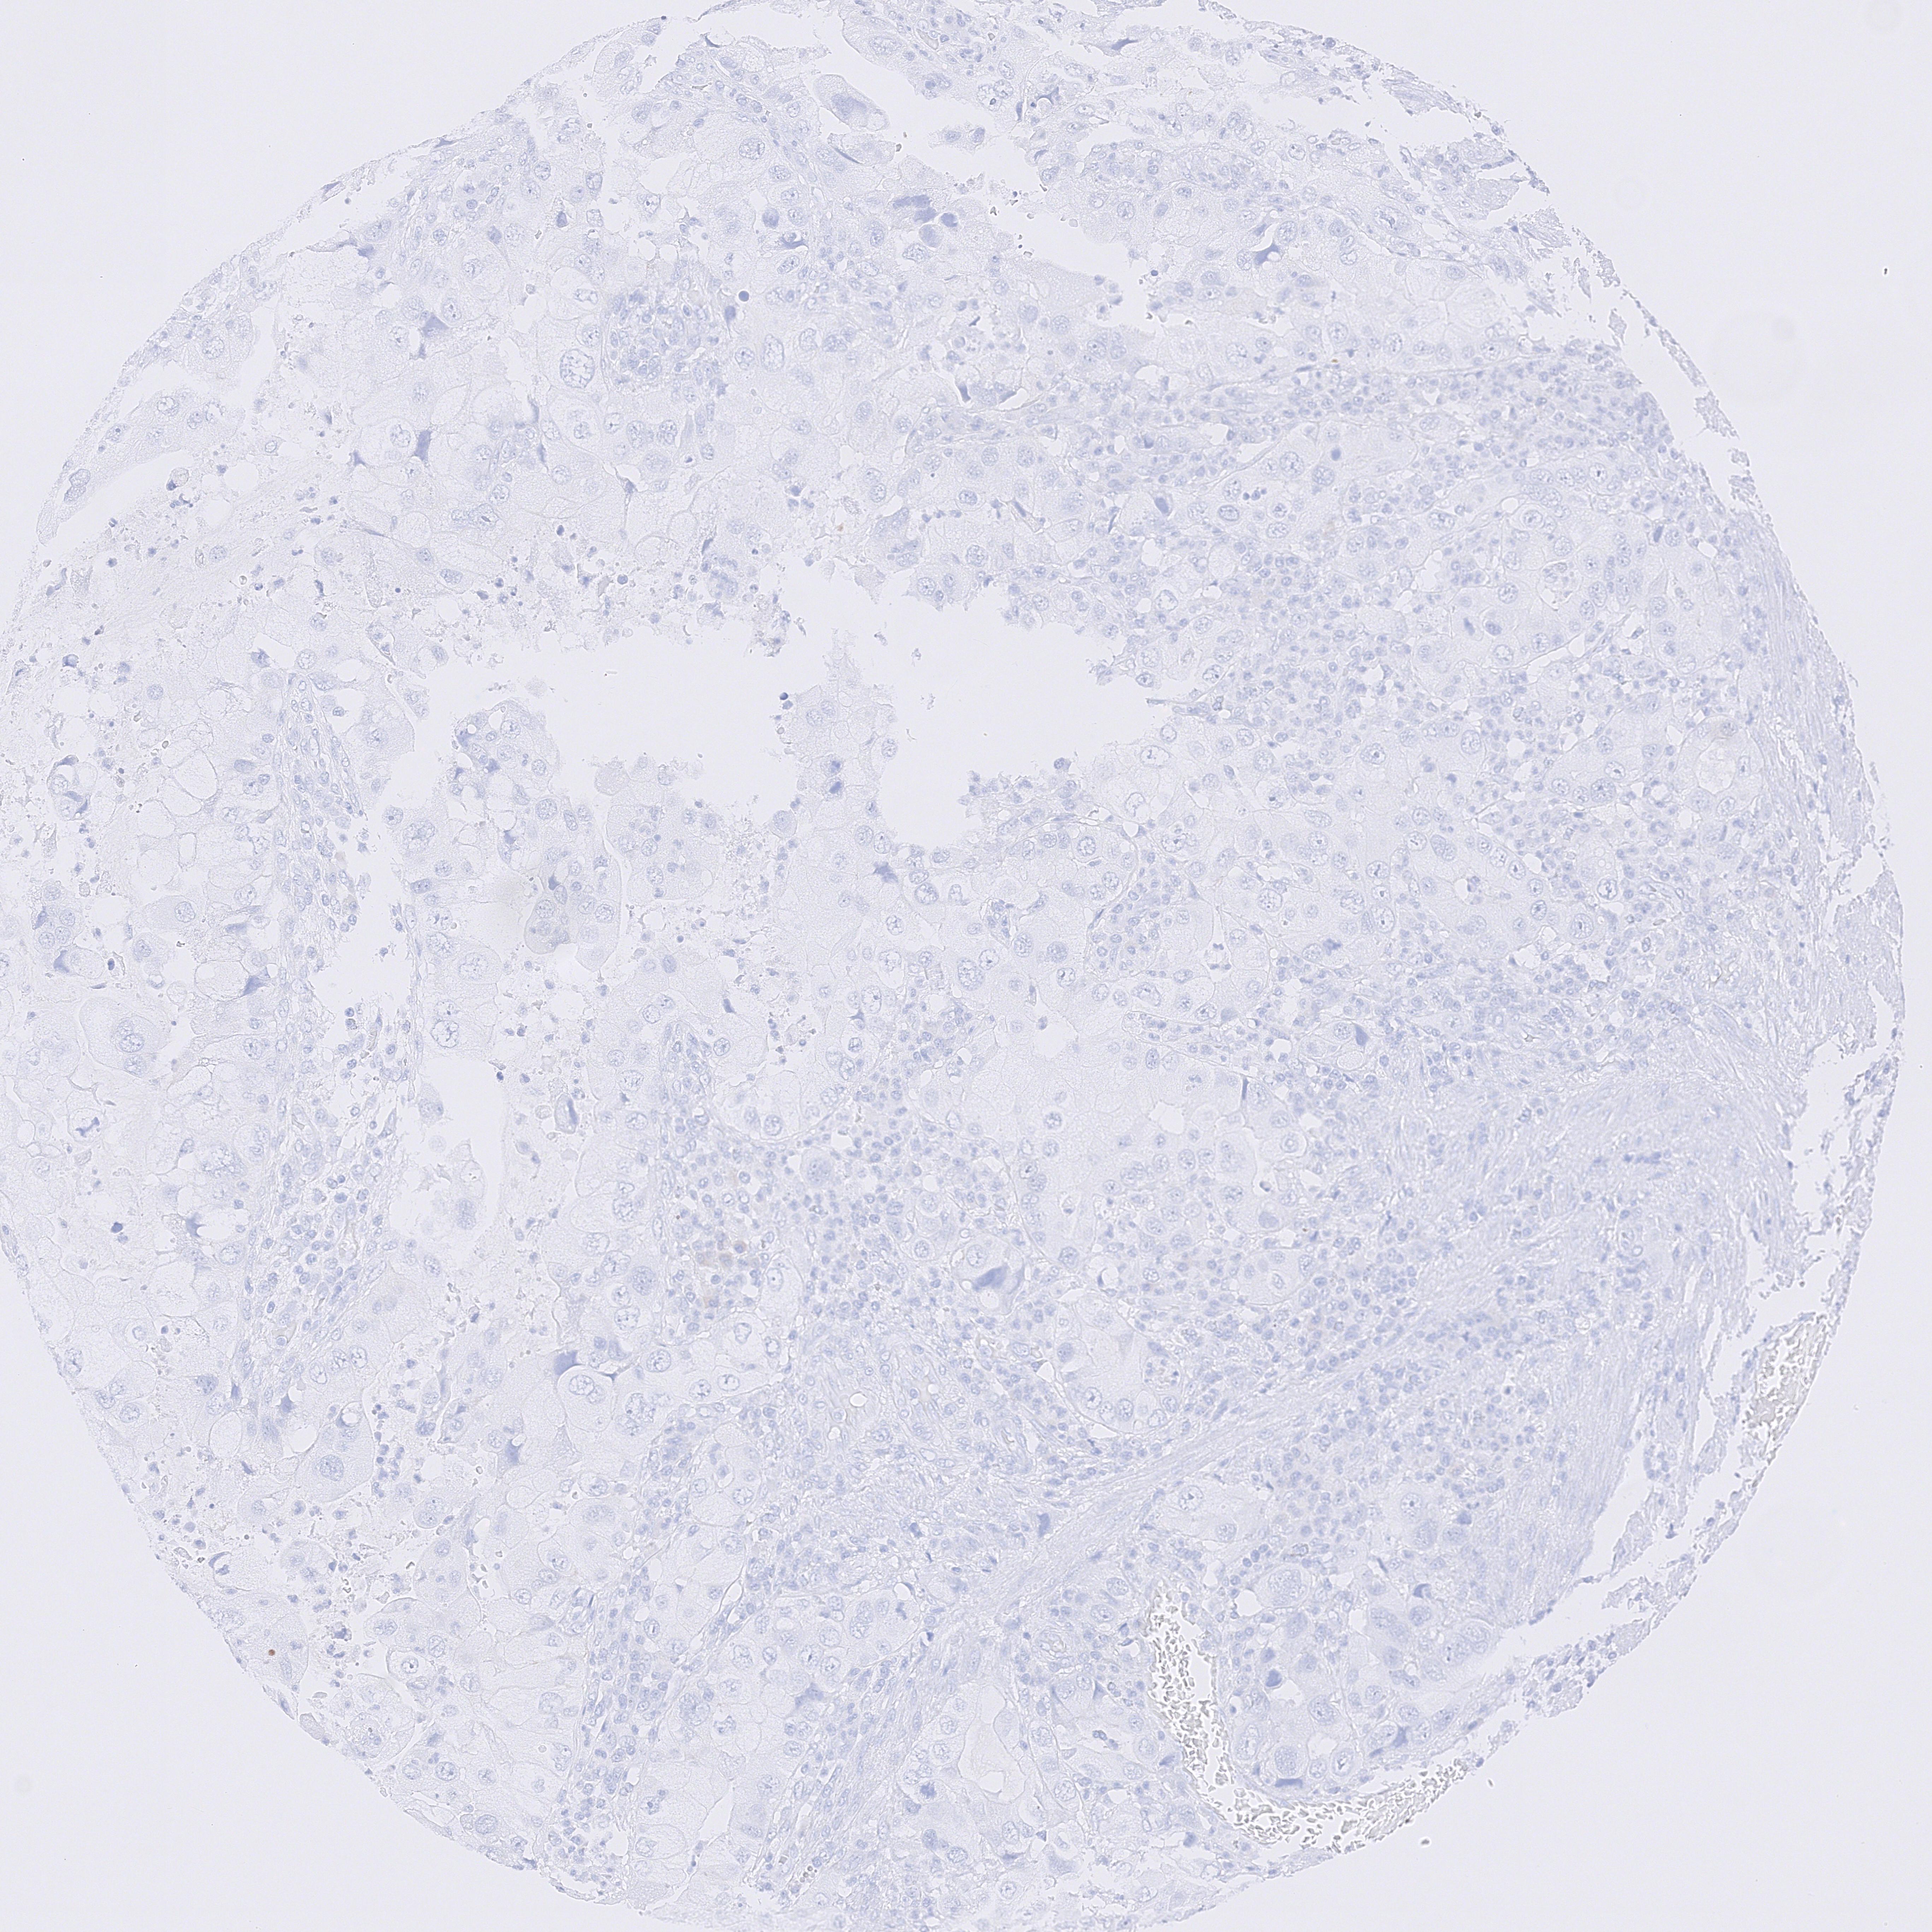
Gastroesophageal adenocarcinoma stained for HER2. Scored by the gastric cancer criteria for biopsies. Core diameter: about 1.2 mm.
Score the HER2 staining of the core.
HER2 score 0, negative.